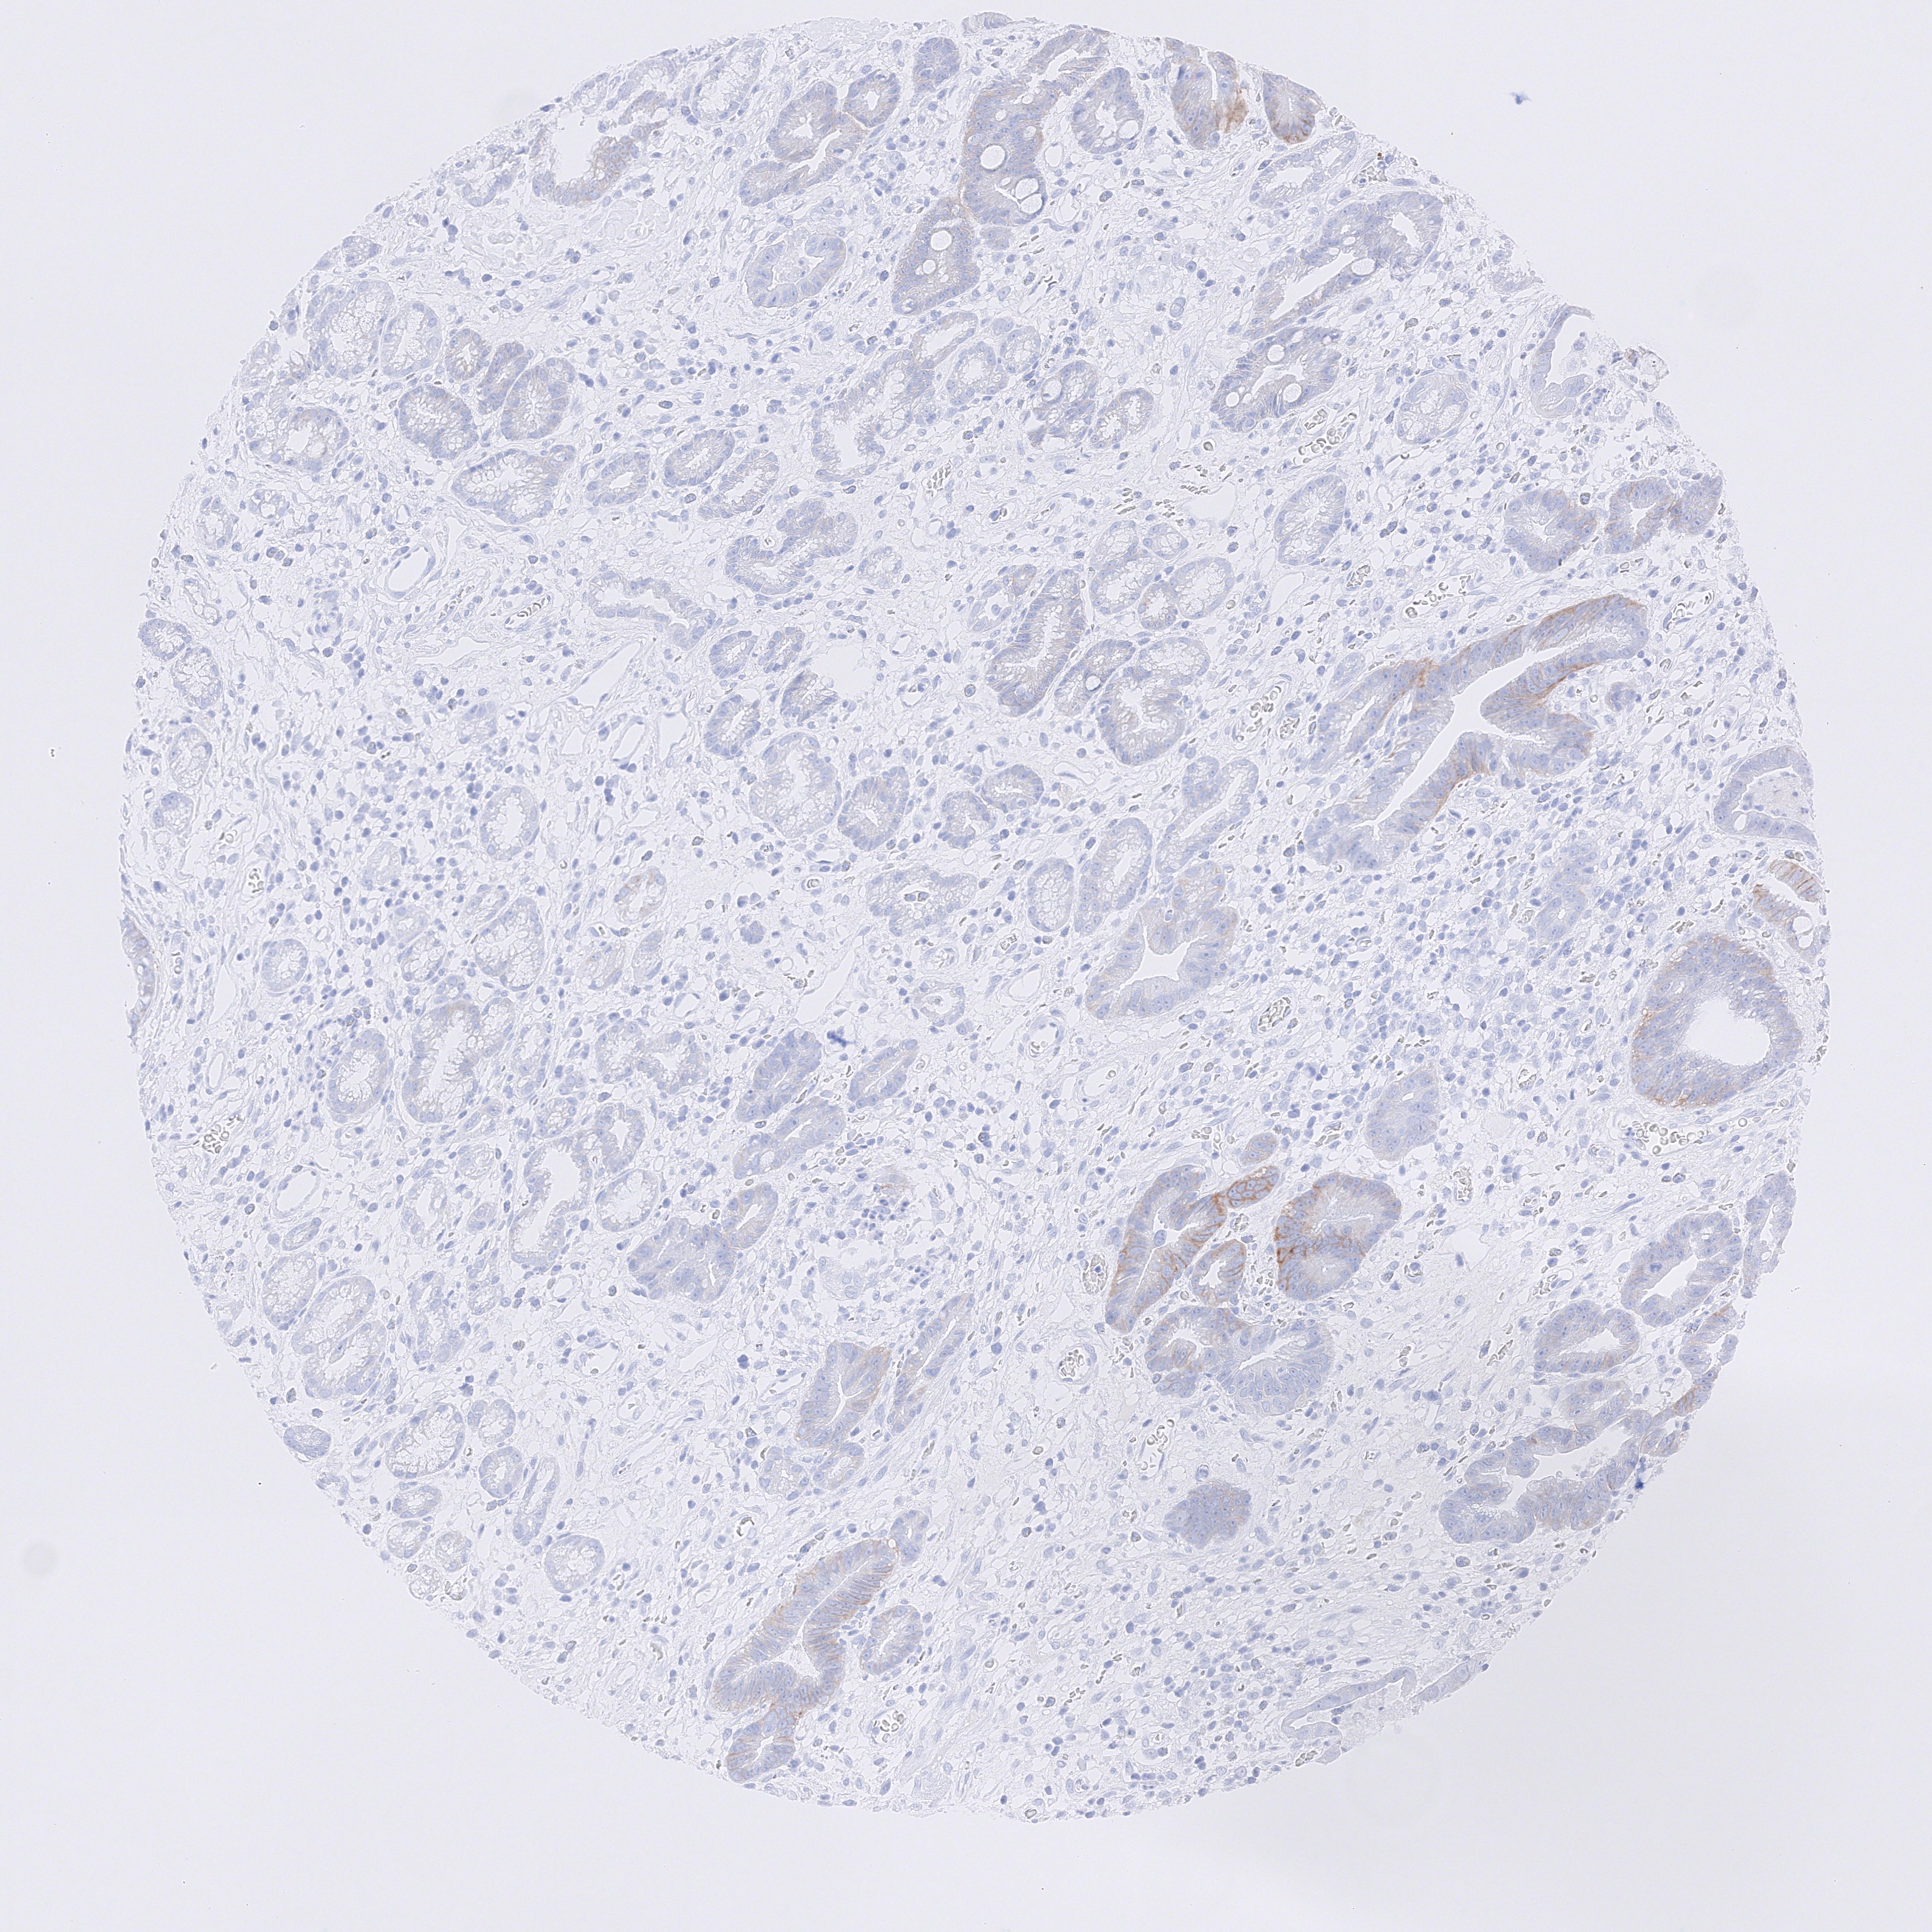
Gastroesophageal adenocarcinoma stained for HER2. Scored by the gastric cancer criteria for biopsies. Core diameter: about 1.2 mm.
Negative for HER2 by immunohistochemistry (score 1+).